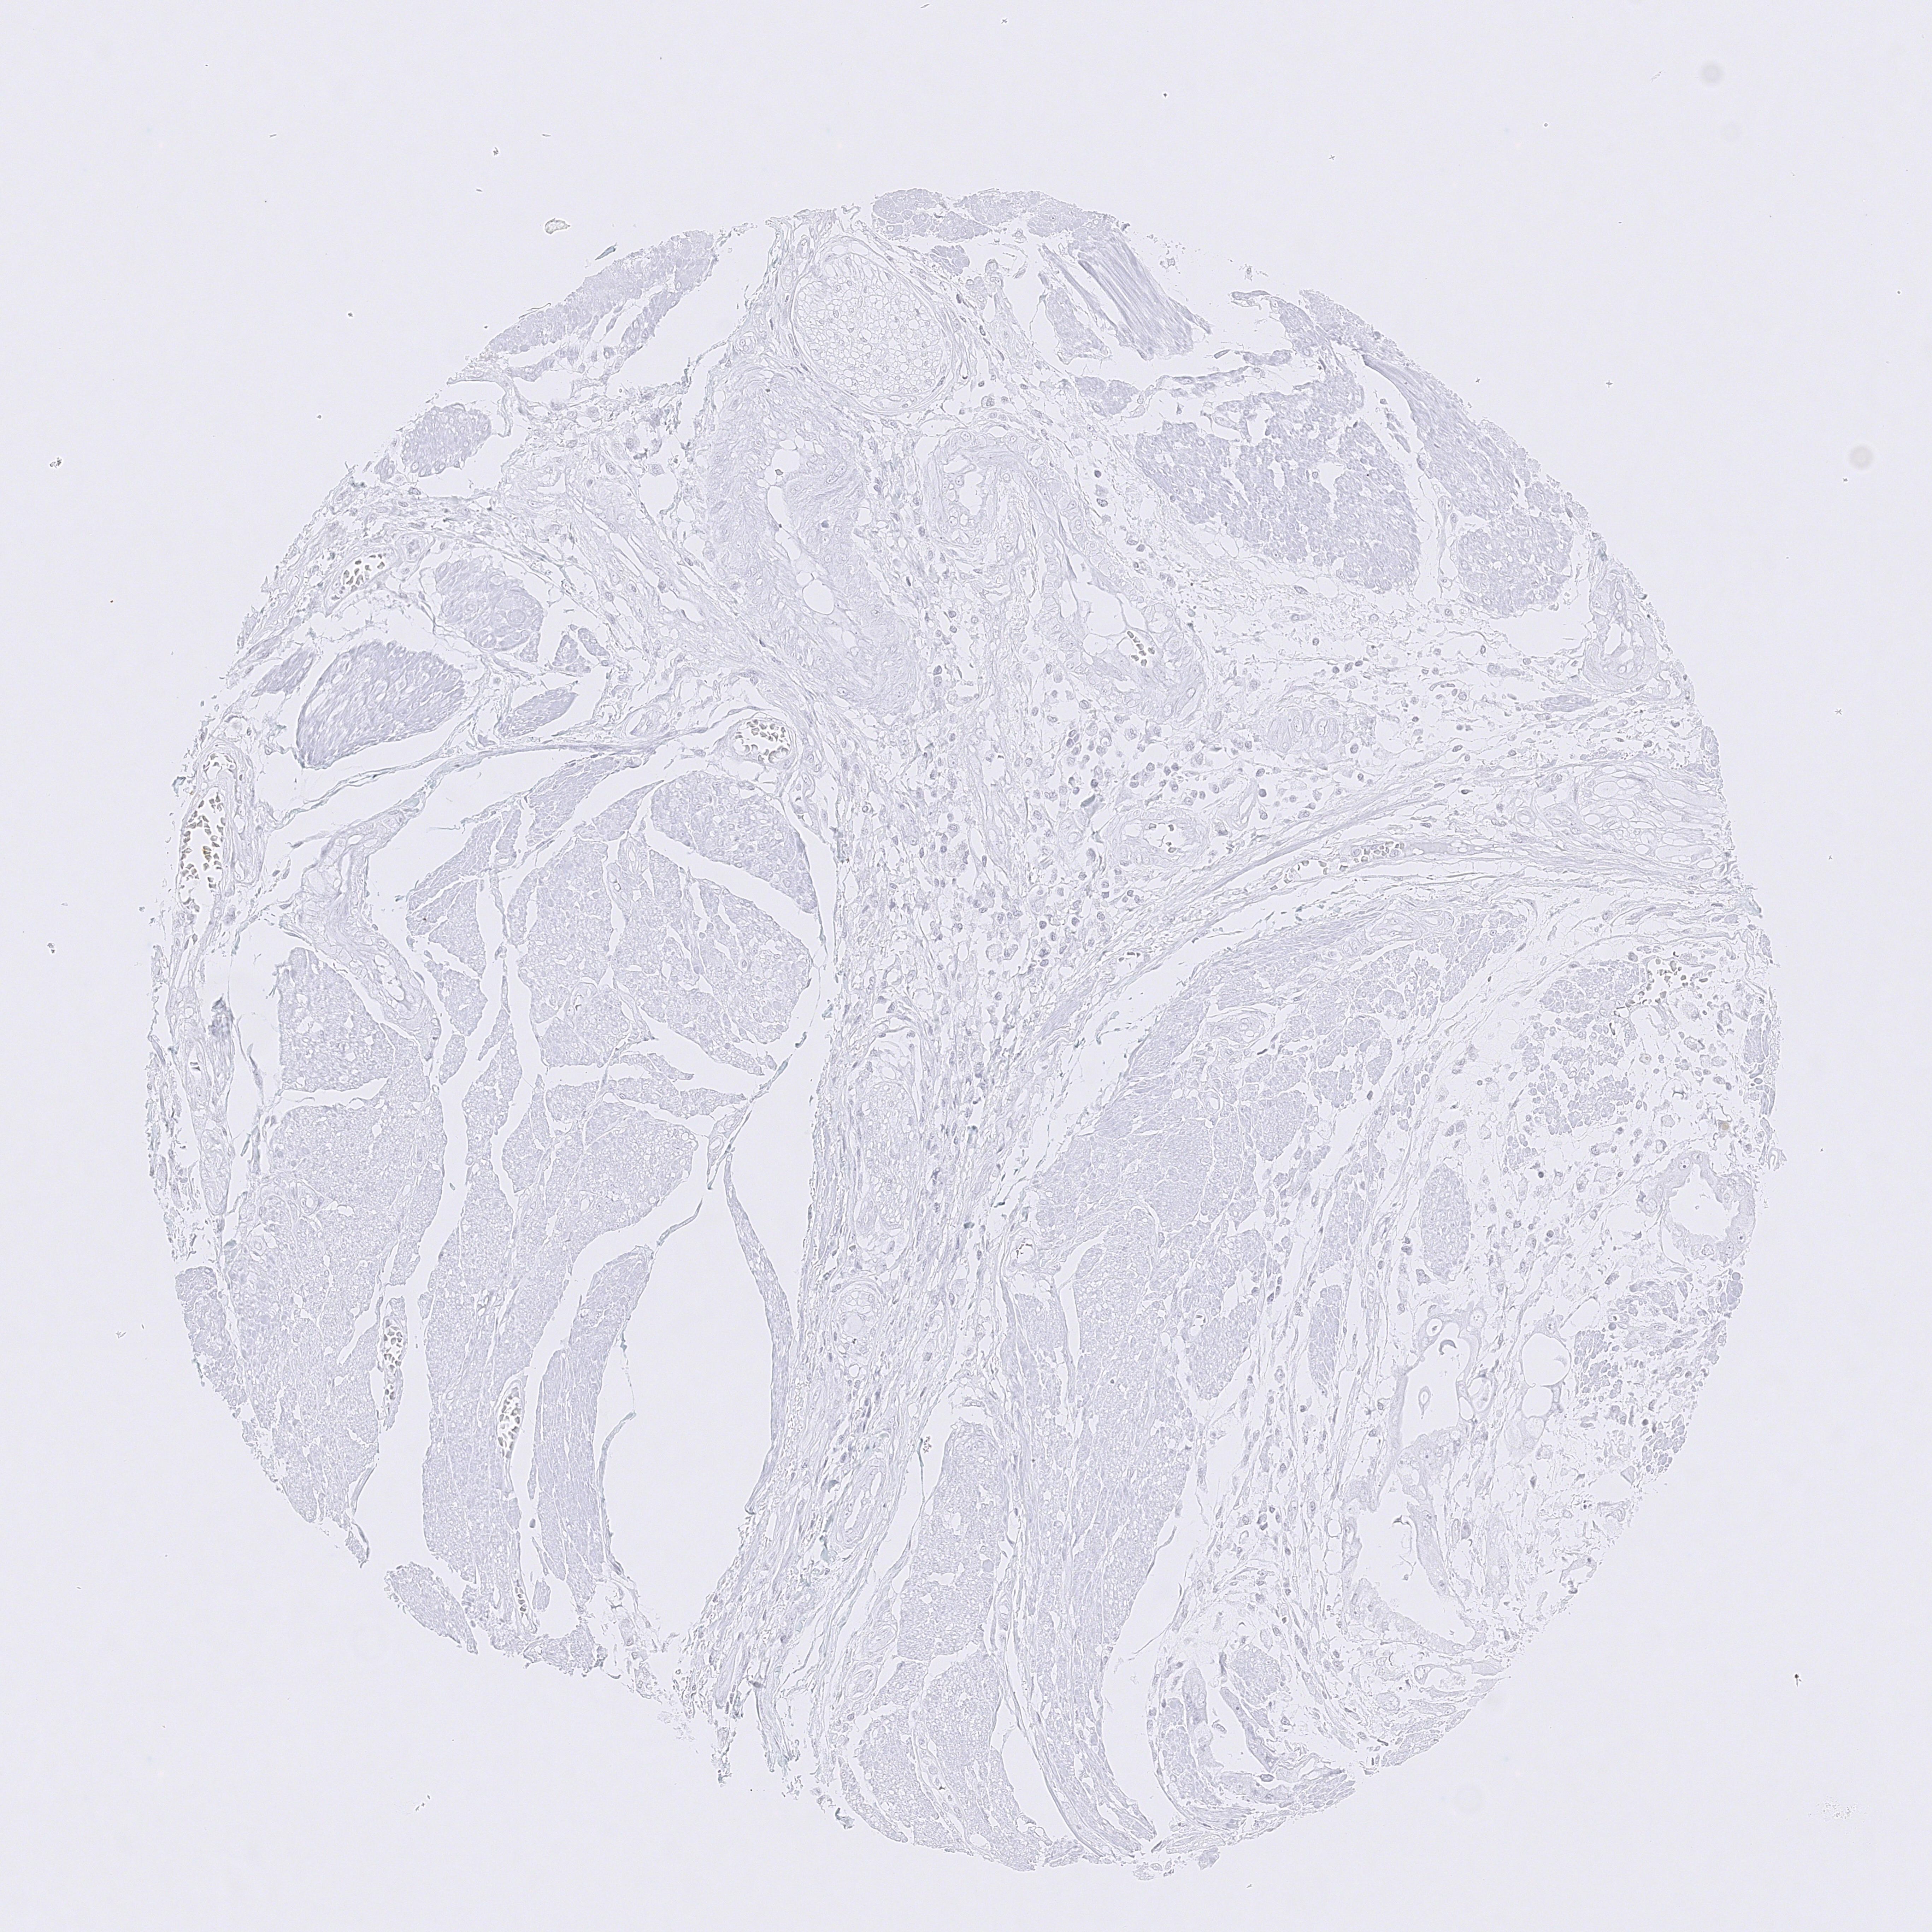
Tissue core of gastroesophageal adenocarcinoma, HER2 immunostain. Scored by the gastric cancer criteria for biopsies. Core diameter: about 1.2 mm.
Score 0, which is negative.